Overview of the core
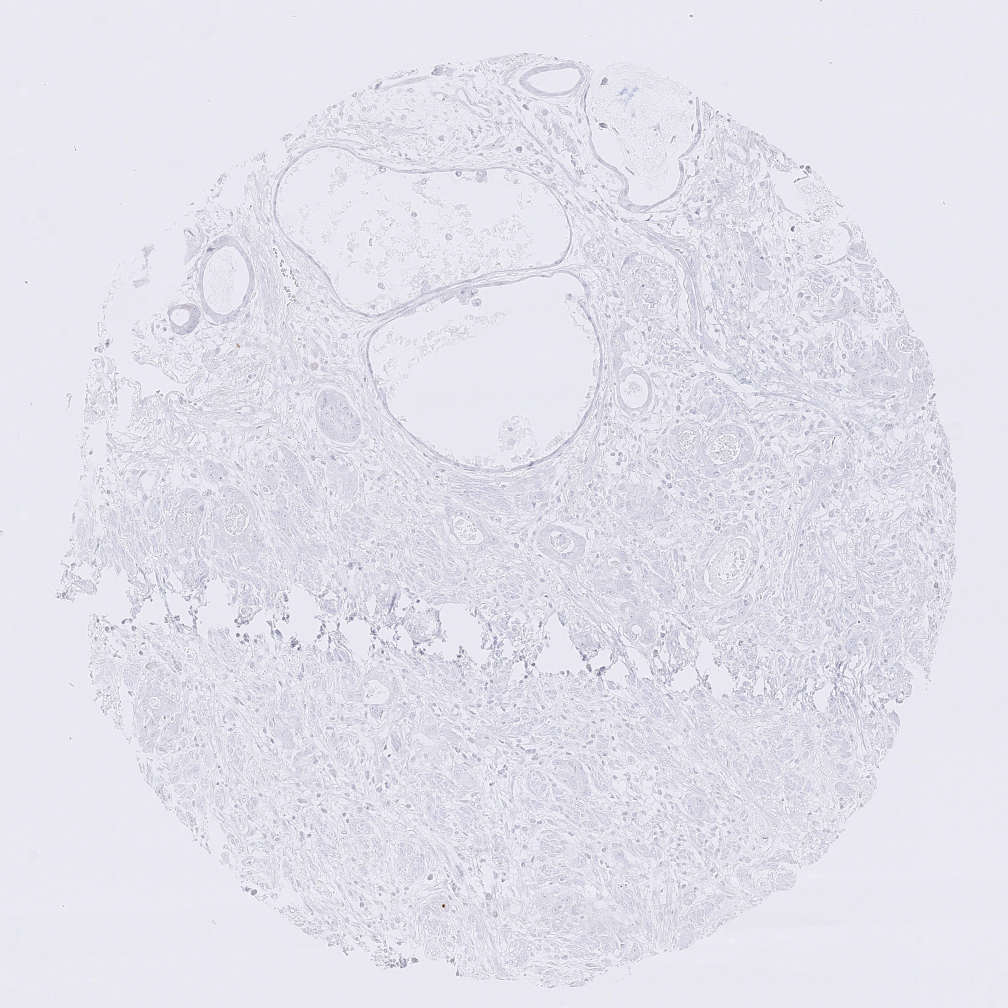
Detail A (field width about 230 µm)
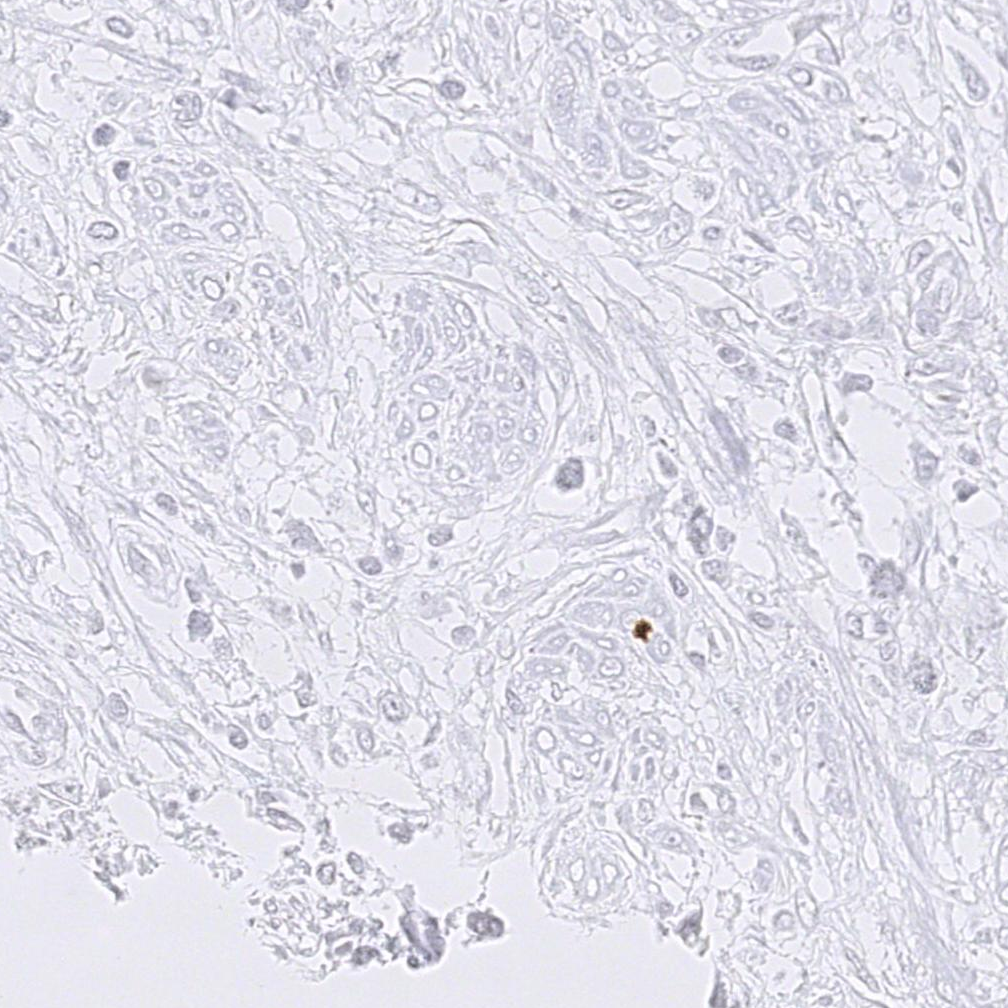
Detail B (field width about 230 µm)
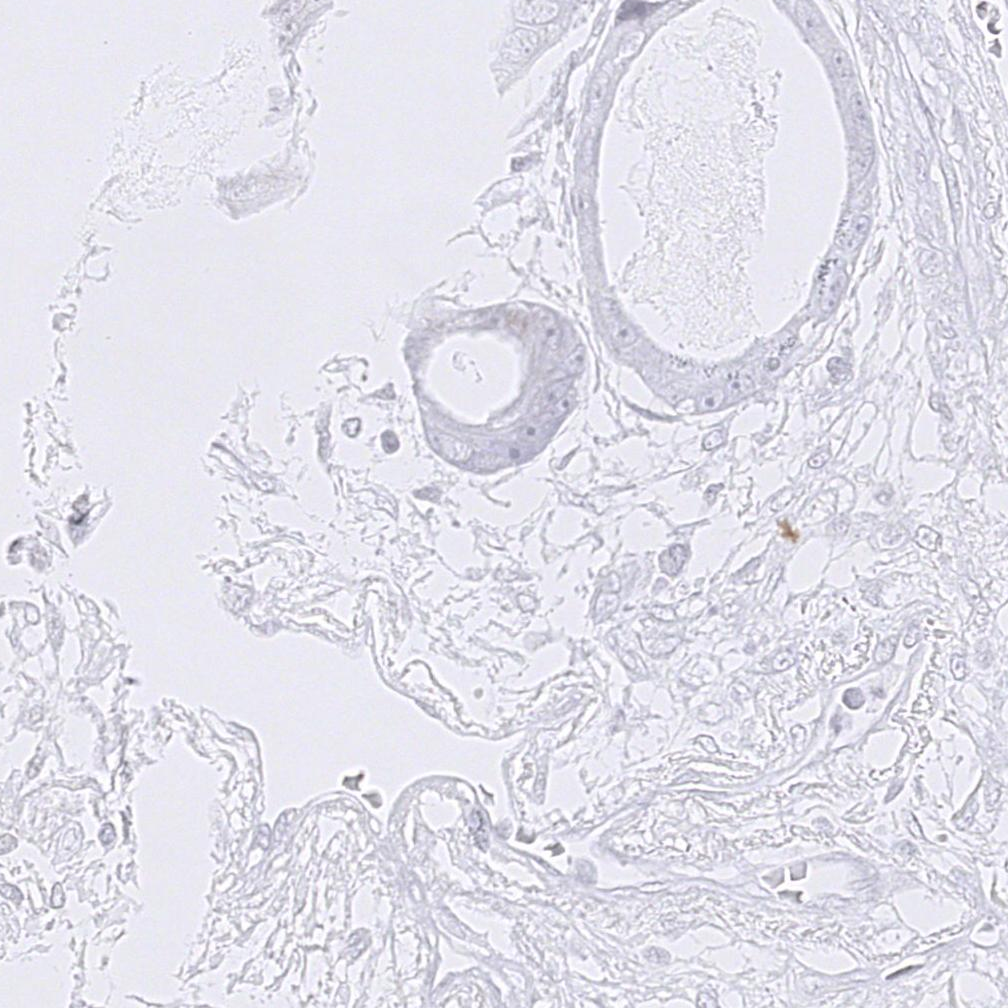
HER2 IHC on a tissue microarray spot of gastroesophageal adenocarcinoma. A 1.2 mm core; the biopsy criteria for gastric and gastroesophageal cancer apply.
IHC score: 0
Interpretation: negative